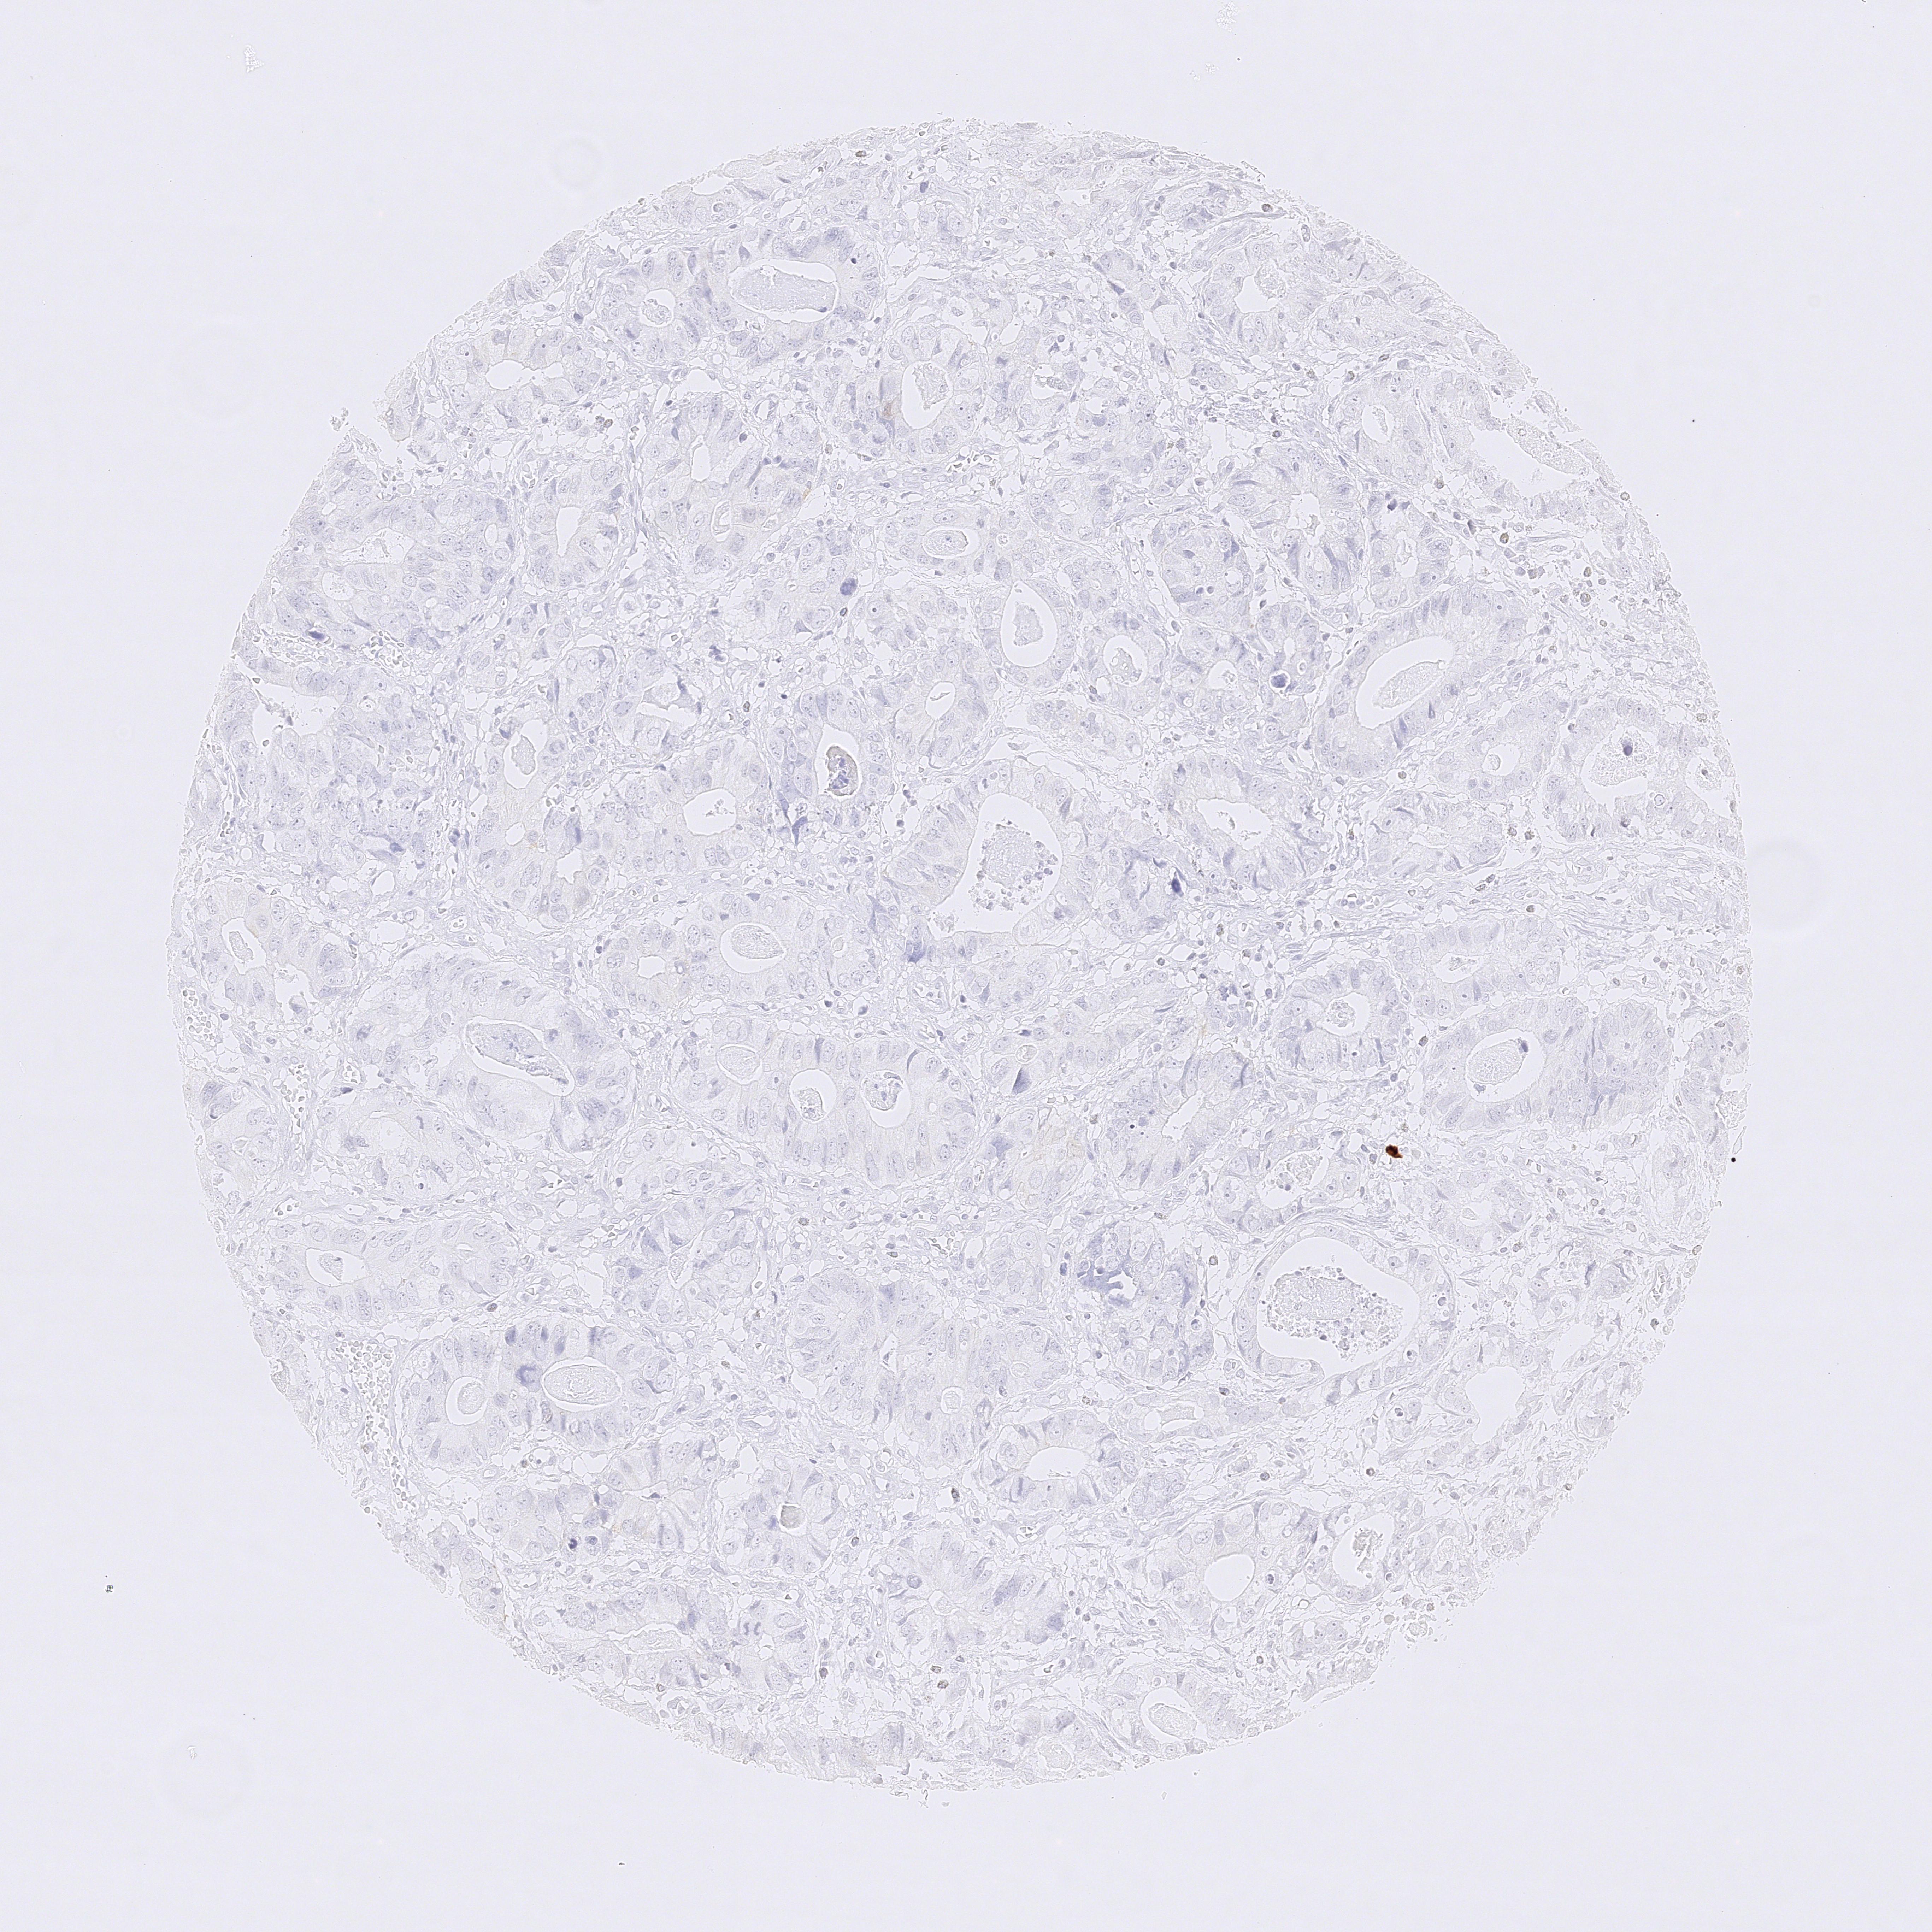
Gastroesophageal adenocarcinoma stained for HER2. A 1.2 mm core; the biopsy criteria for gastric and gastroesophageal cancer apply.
HER2 IHC score 0, defined as no group of 5 or more tumor cells with membrane staining. The result is negative.